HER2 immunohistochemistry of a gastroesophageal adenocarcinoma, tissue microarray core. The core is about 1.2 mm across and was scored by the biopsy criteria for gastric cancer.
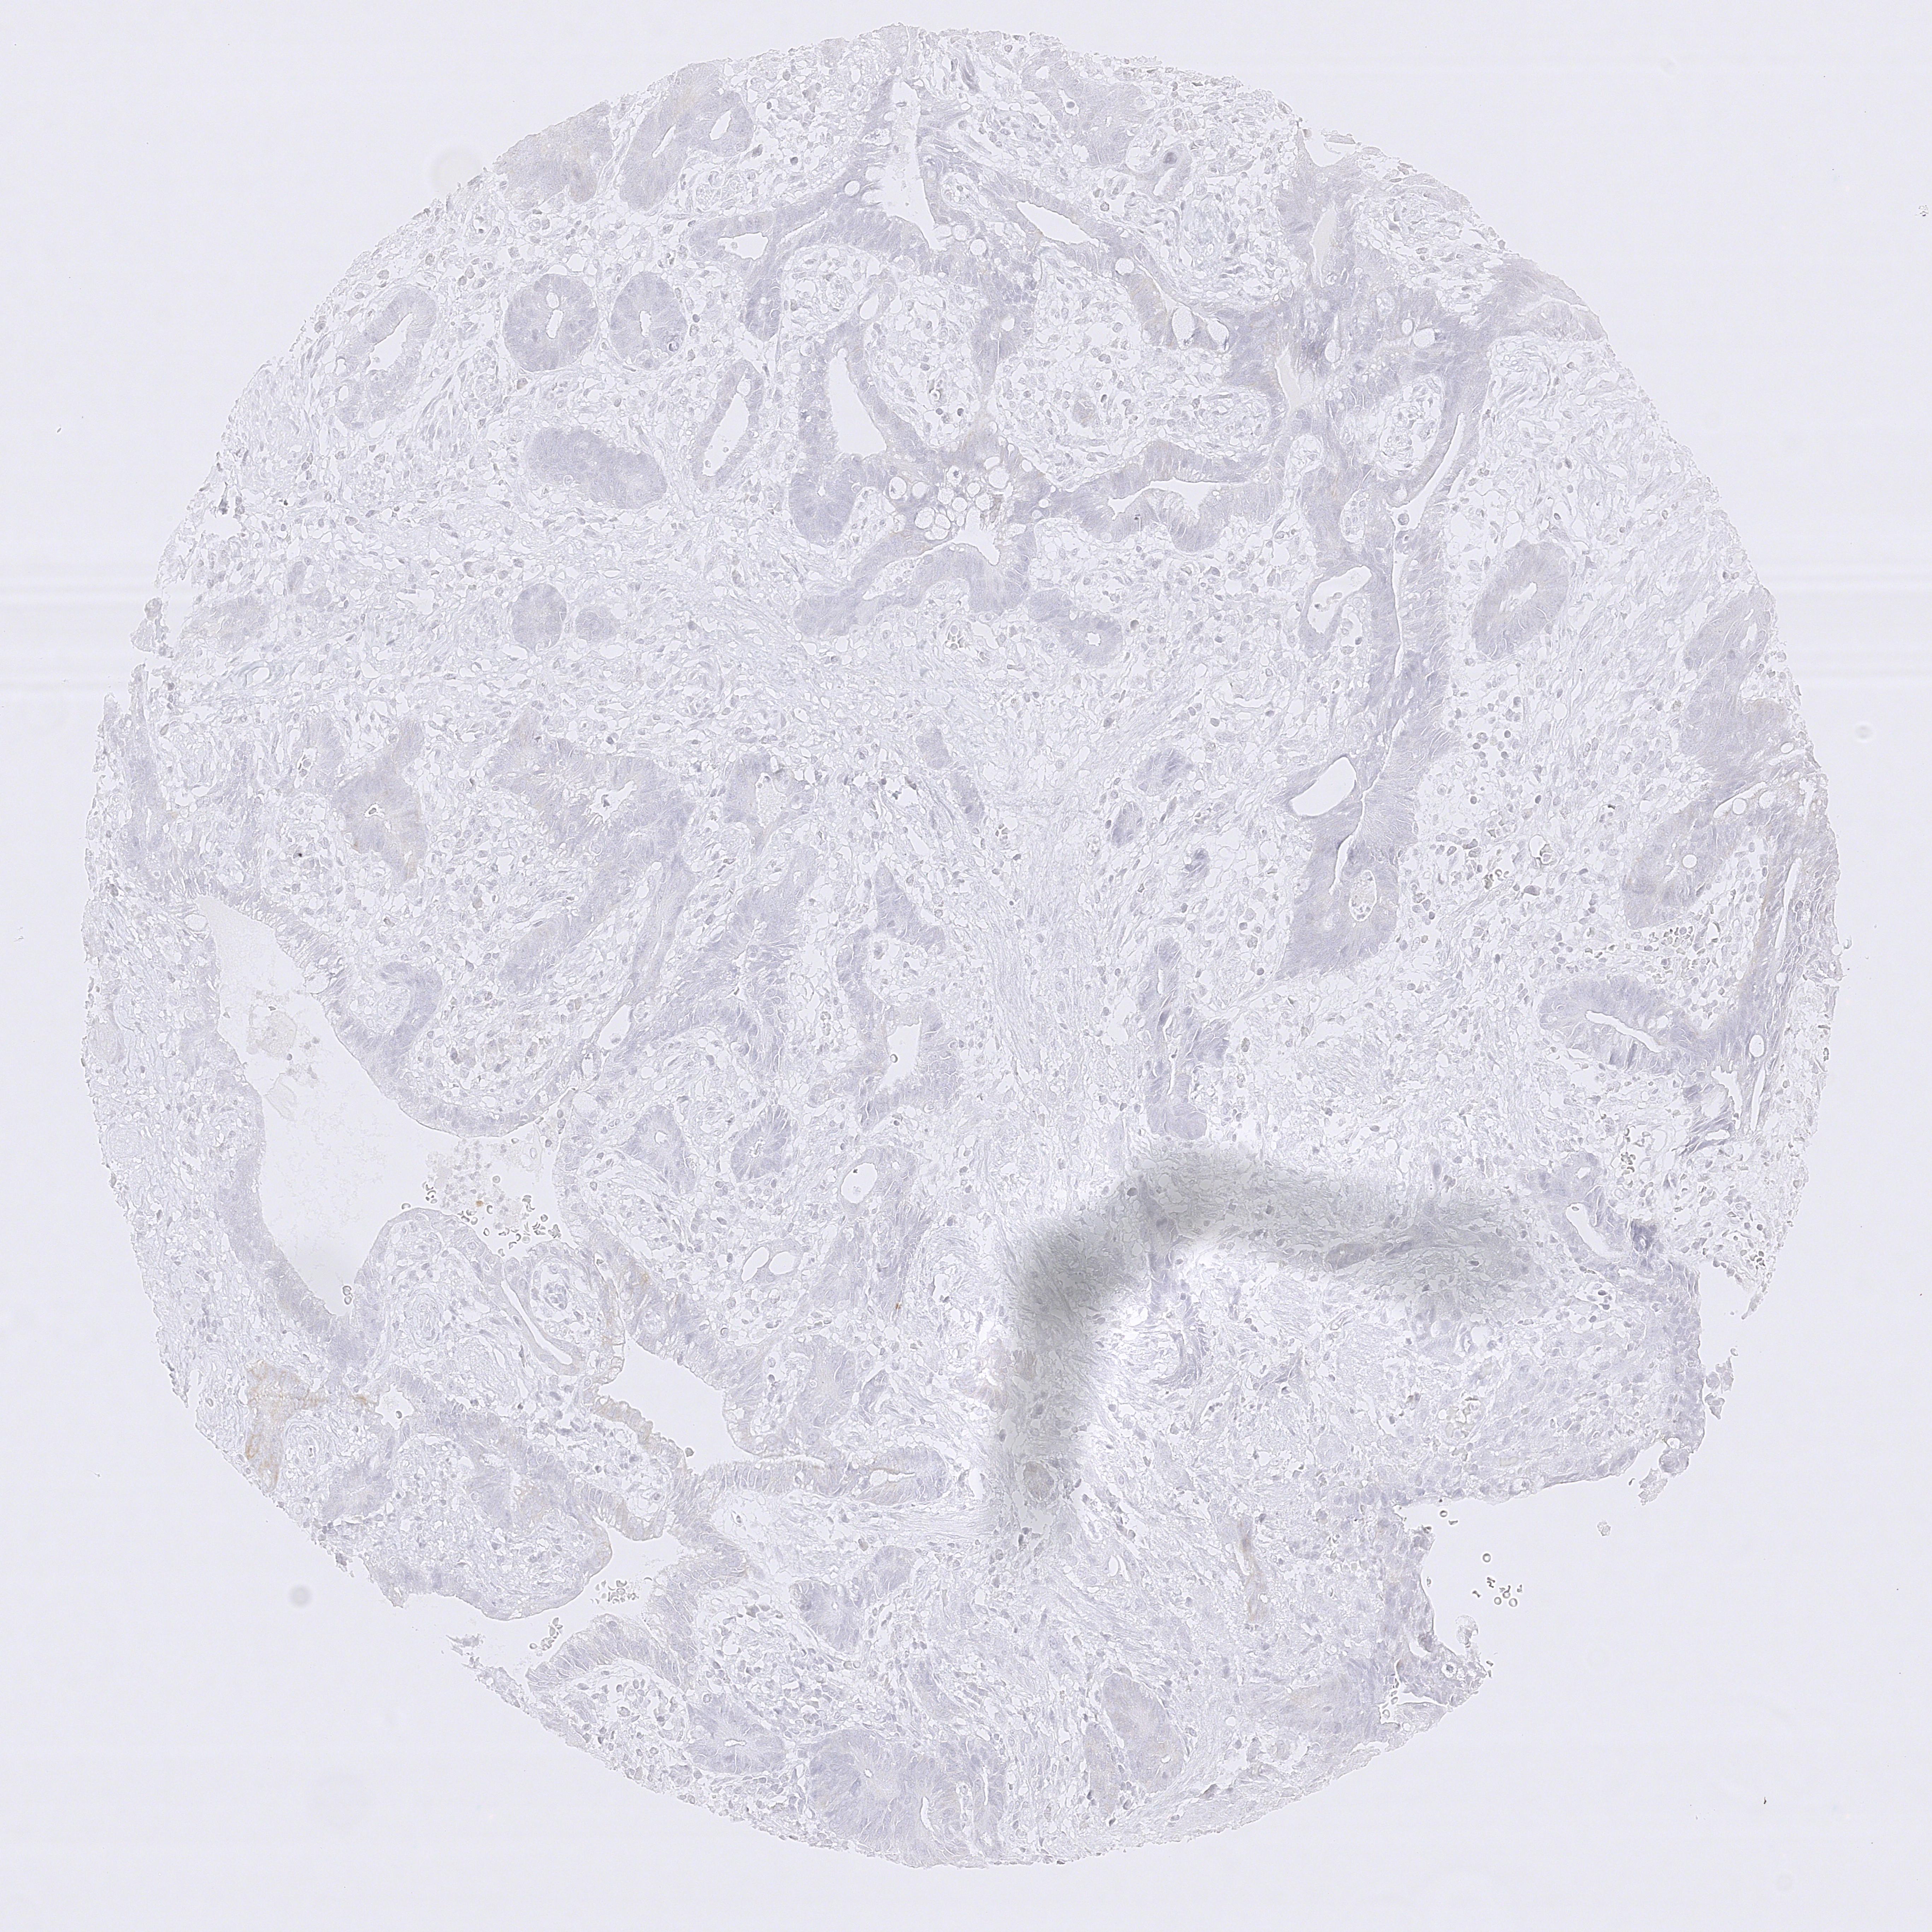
{"her2_ihc_score": "0", "interpretation": "negative"}